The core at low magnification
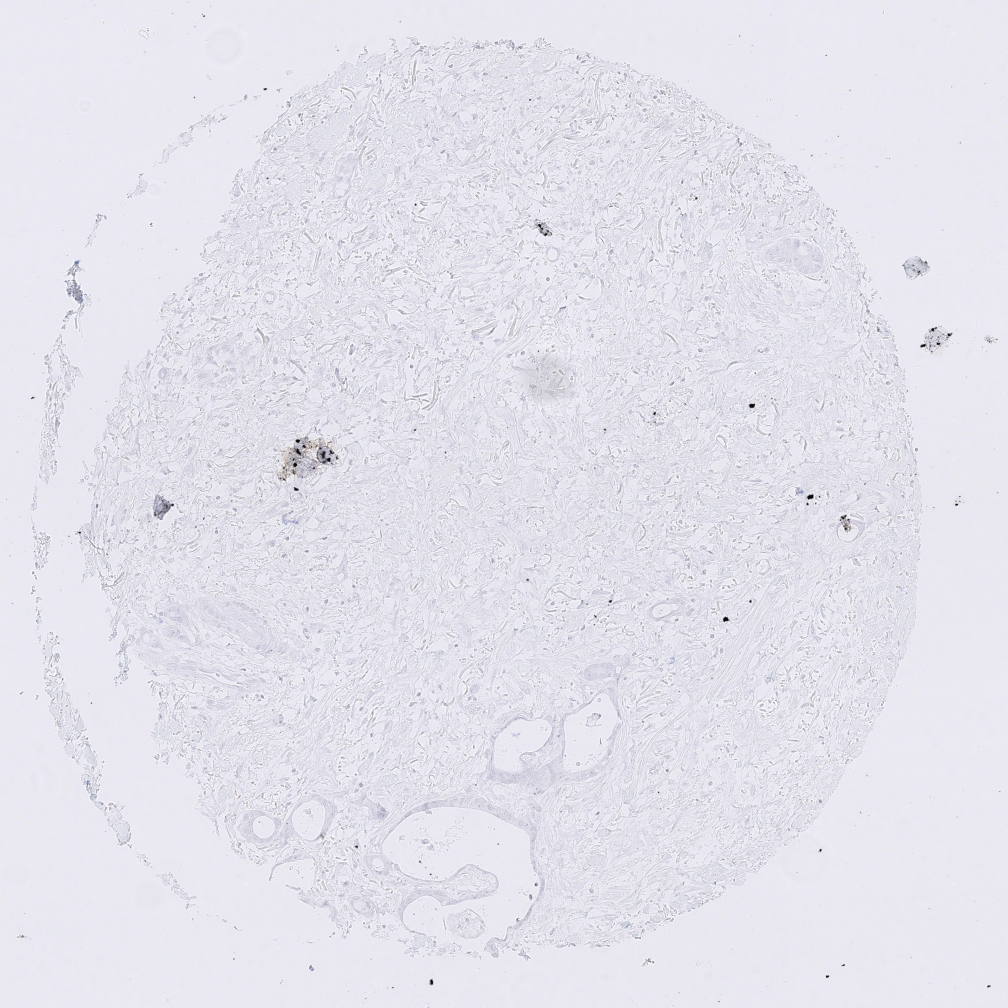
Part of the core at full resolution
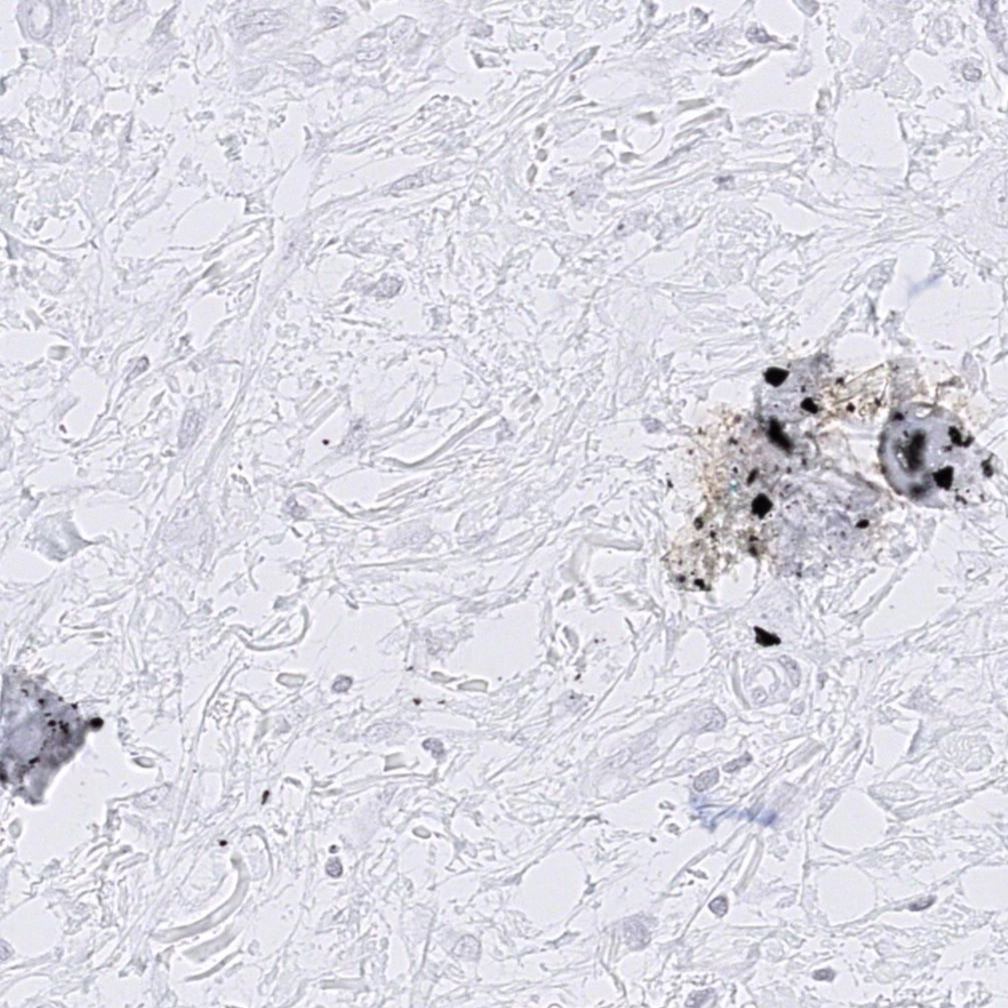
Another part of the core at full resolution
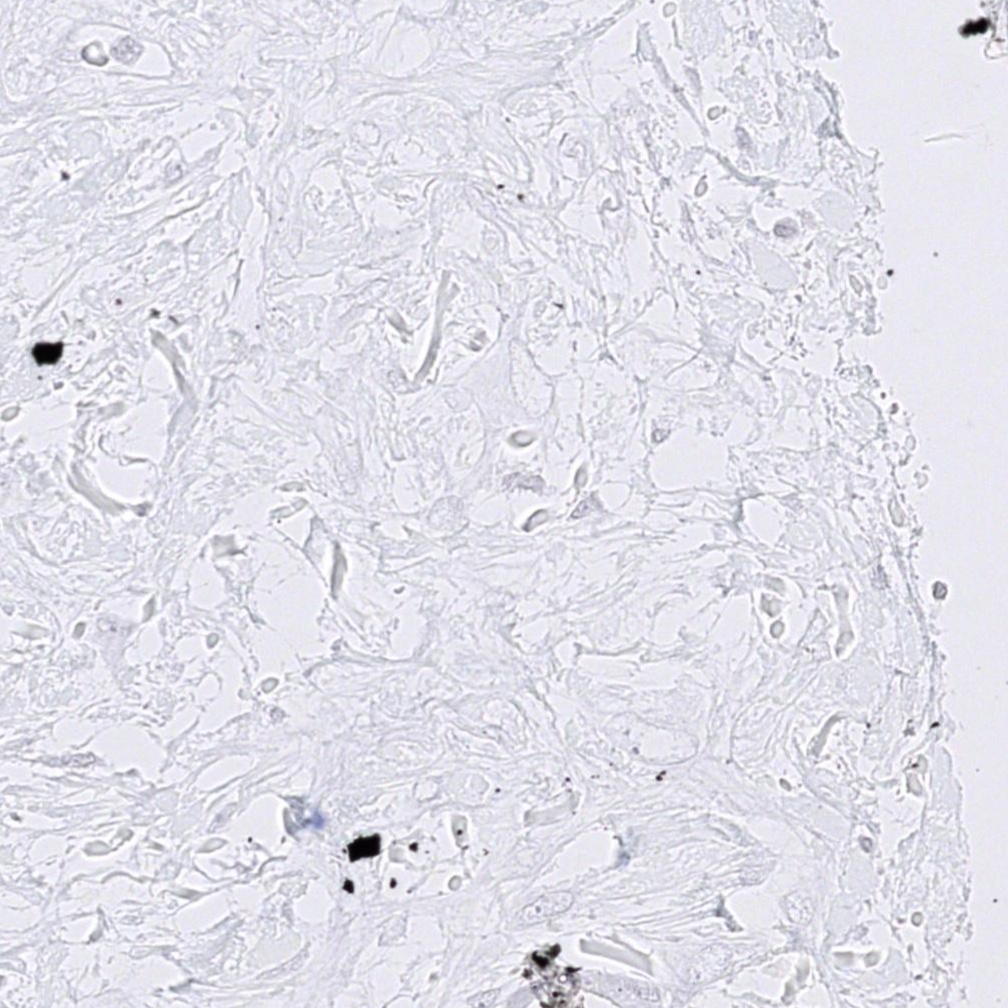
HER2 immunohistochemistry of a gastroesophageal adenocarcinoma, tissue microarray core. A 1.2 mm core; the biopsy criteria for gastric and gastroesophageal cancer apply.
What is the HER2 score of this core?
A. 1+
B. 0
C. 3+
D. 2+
B. 0